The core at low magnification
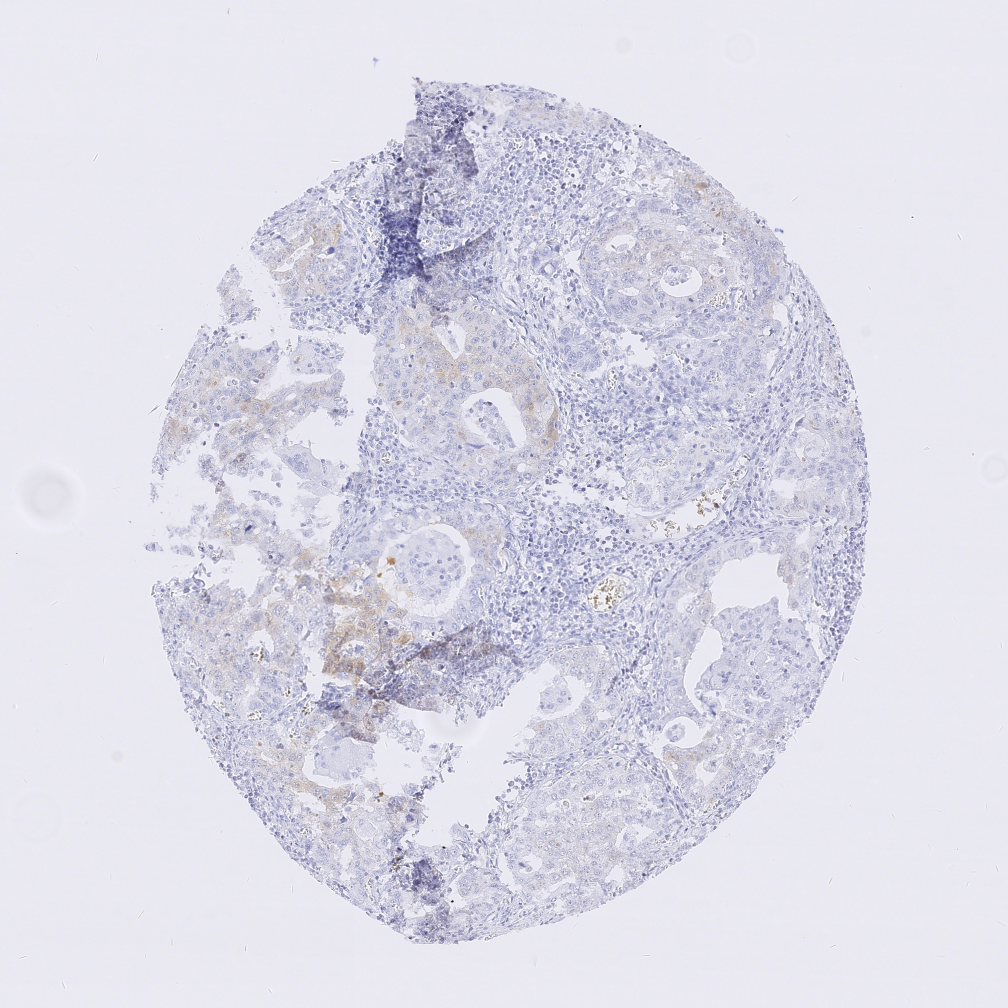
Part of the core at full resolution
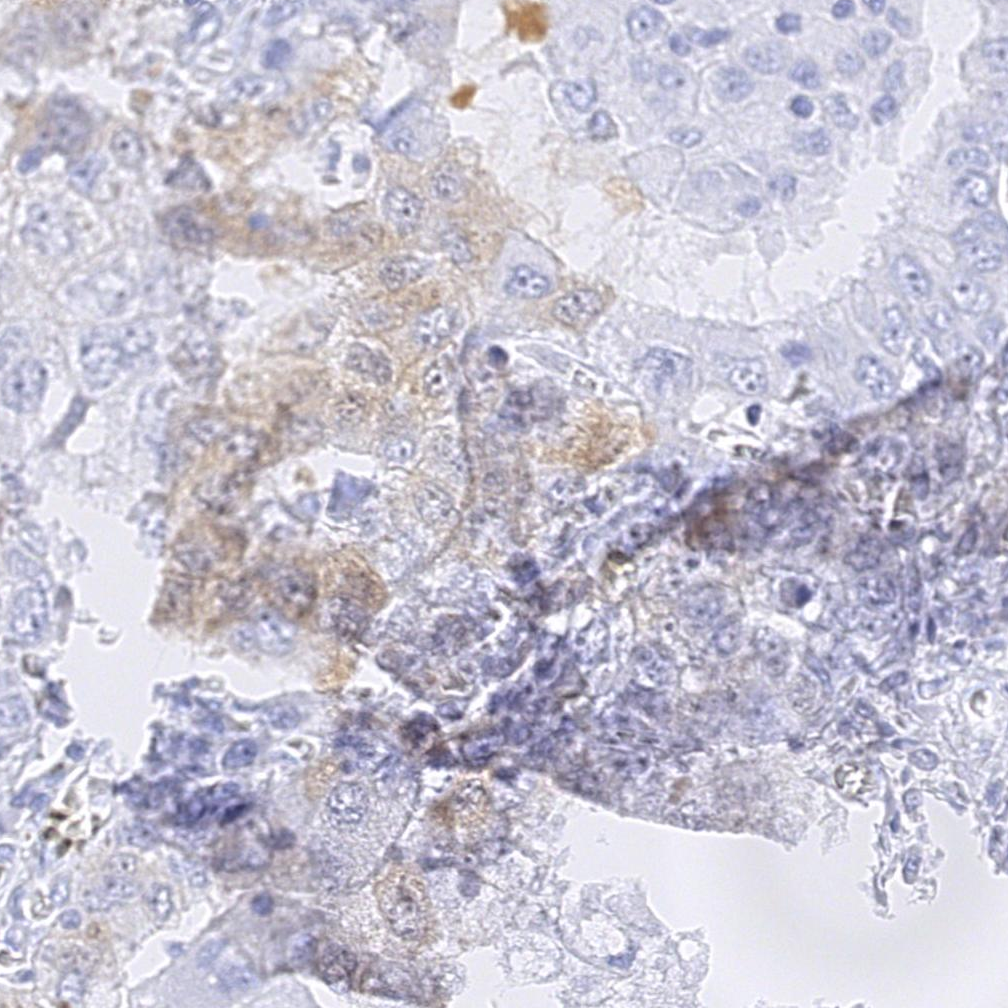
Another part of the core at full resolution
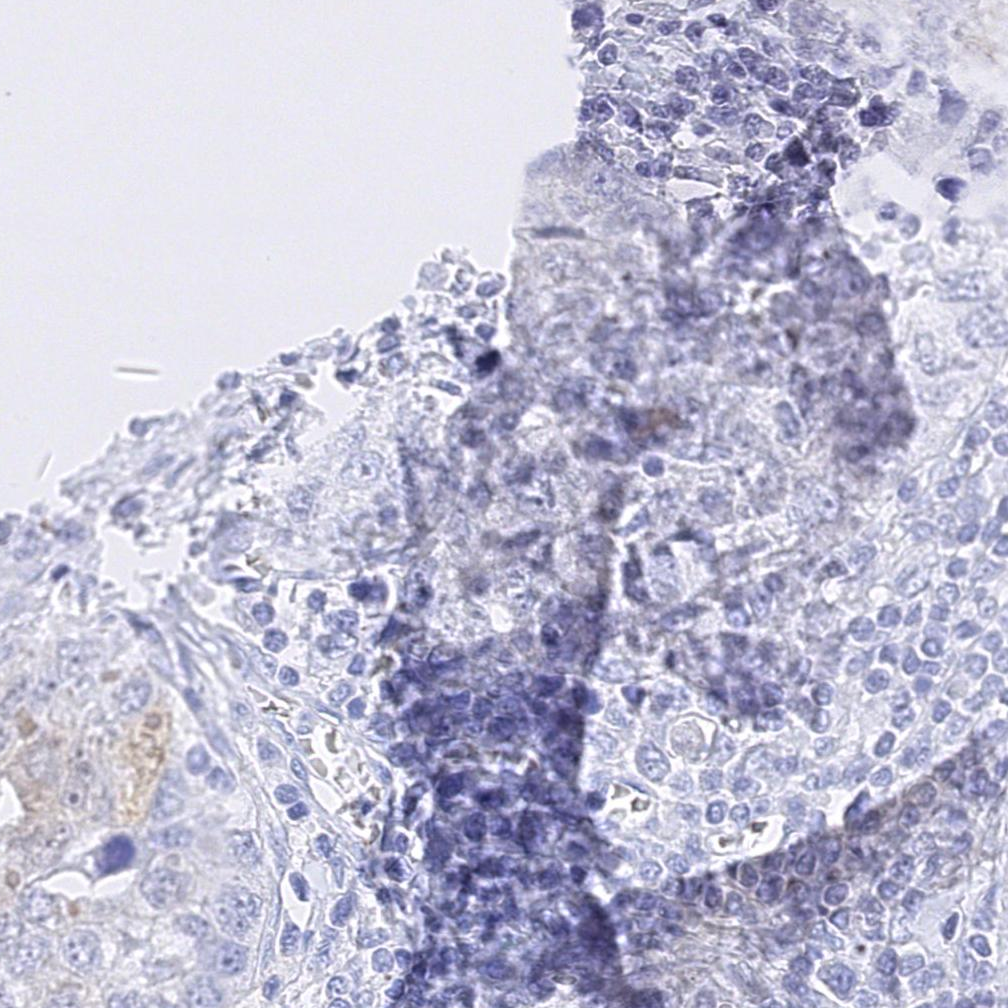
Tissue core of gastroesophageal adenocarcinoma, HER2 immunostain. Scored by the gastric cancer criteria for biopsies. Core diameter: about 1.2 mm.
HER2 score 0, defined as no membrane staining, or staining in fewer than 5 tumor cells. The result is negative.